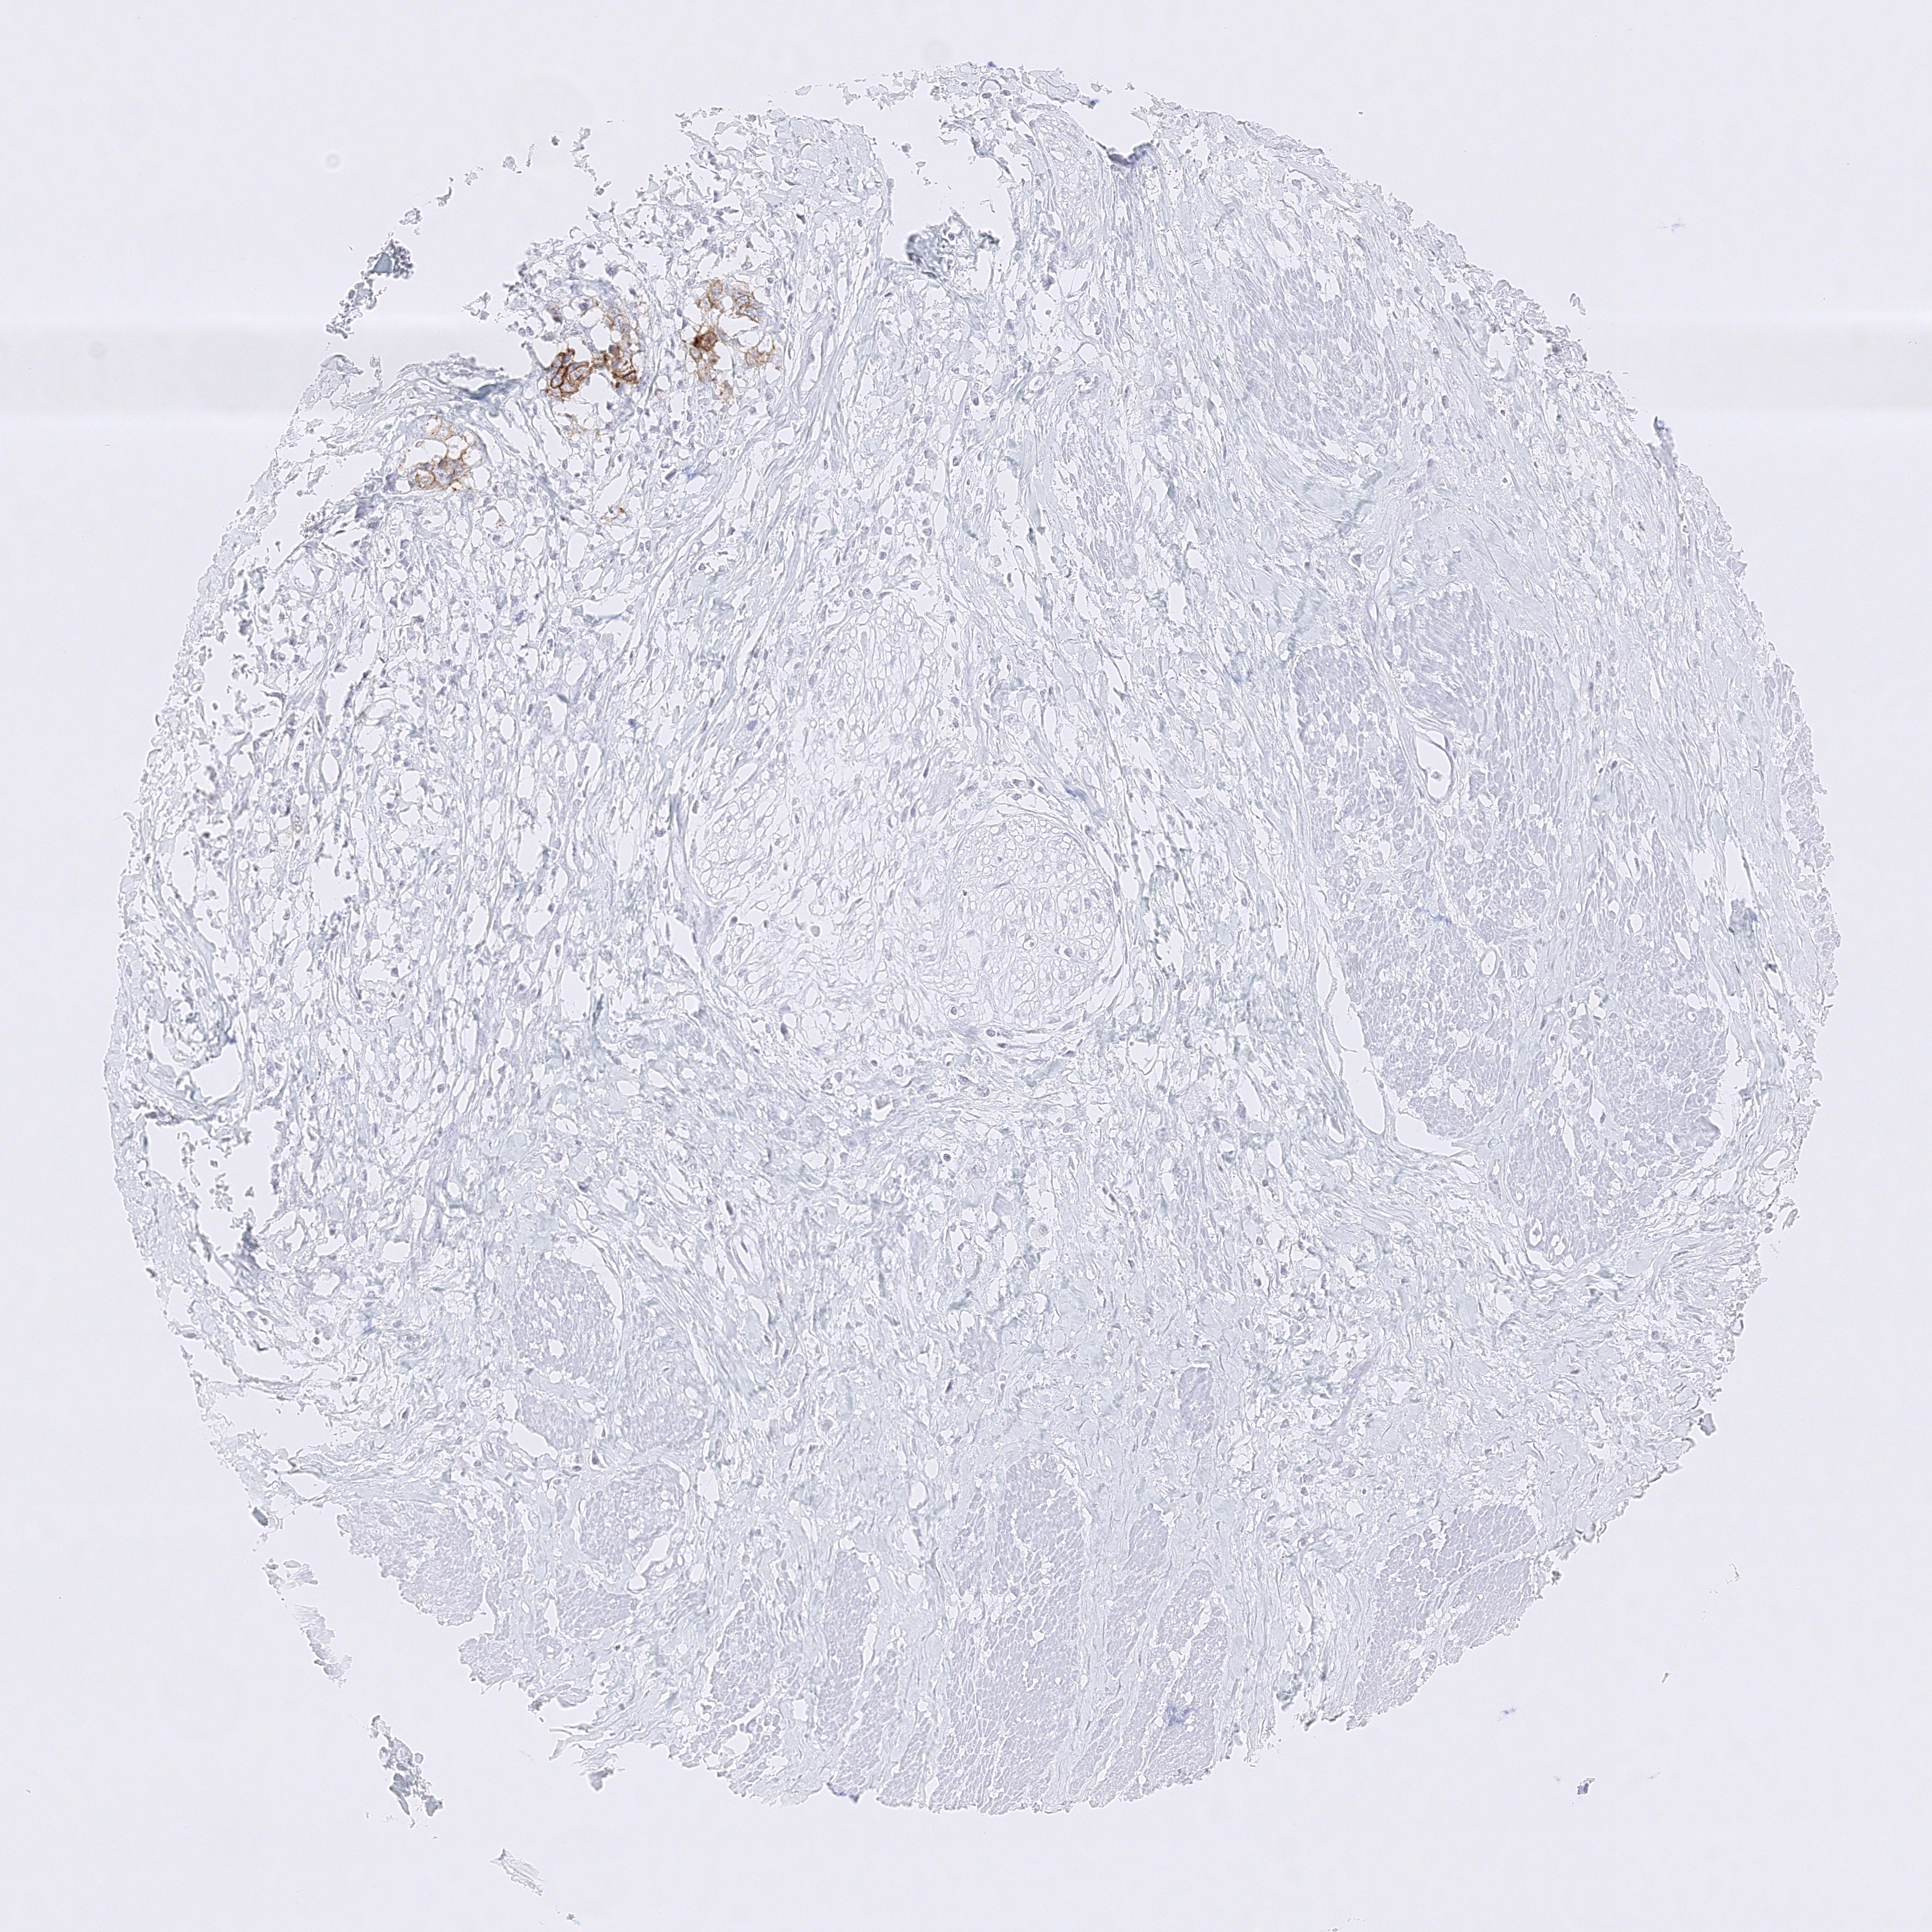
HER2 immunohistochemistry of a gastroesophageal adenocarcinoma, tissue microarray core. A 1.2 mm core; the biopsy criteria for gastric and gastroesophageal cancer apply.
Score 3+, which is positive.